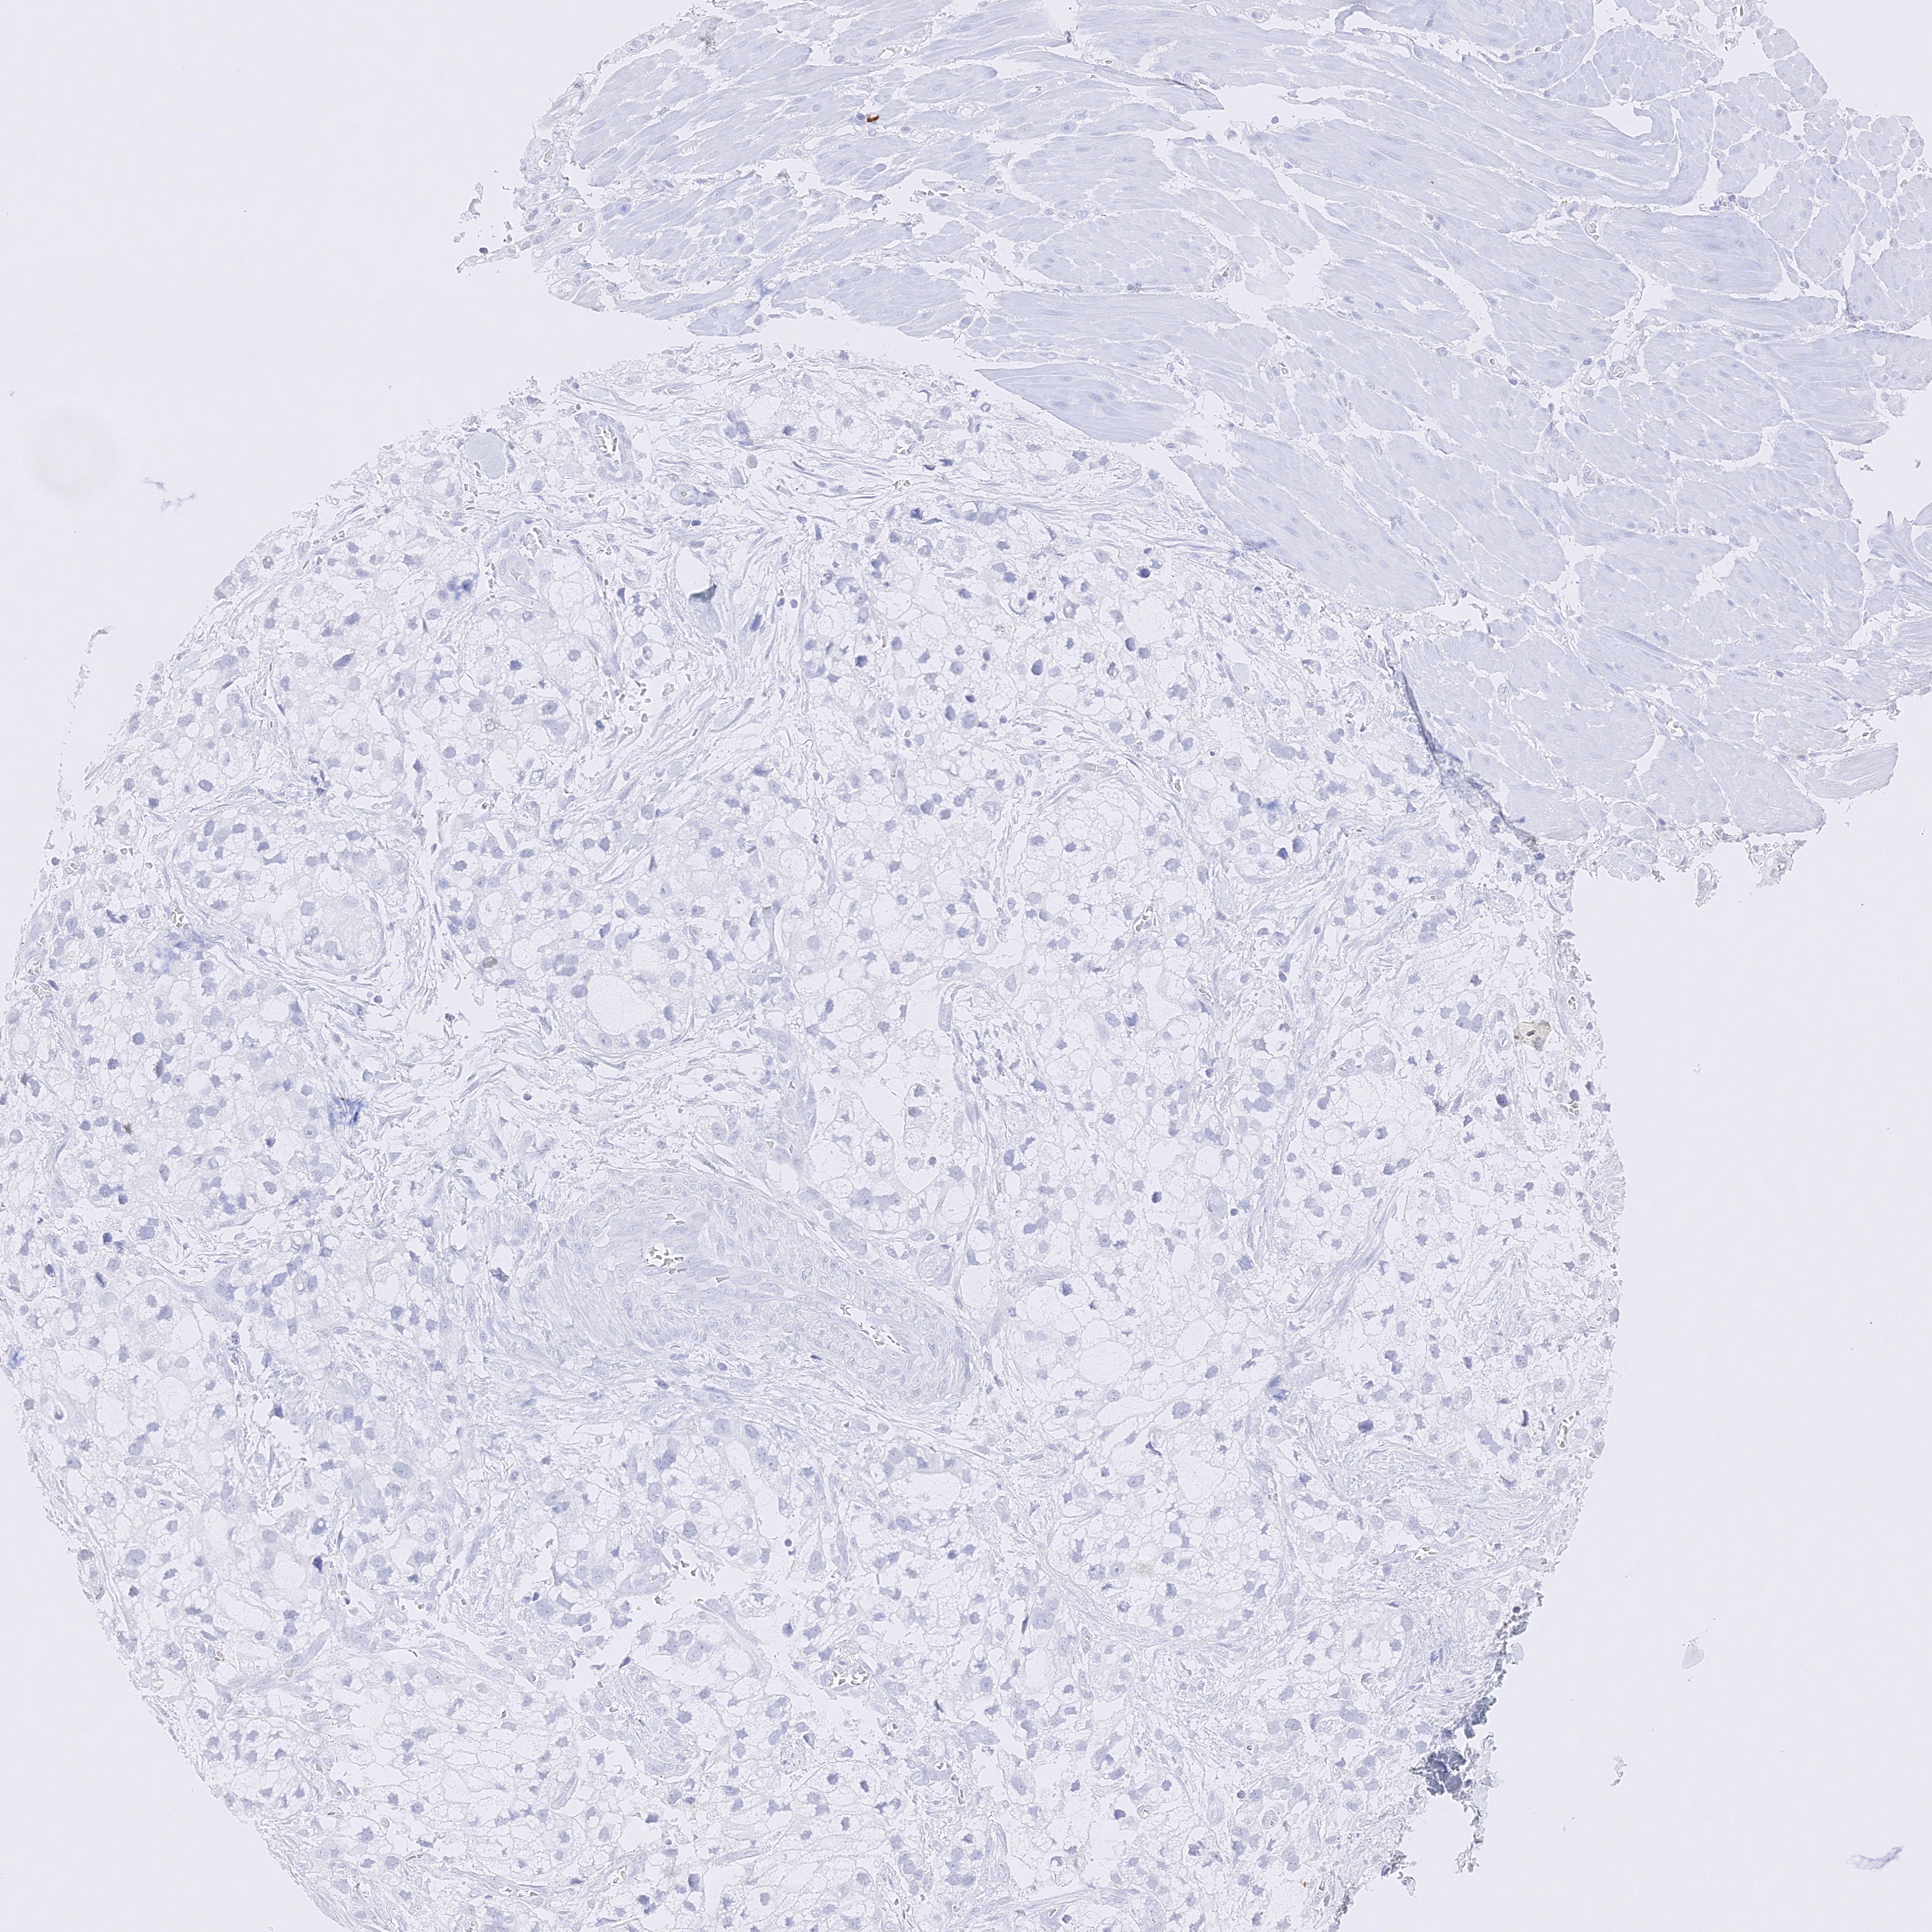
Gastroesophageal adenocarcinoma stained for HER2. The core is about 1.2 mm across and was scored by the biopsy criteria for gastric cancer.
IHC score: 0, negative. This score means no group of 5 or more tumor cells with membrane staining.